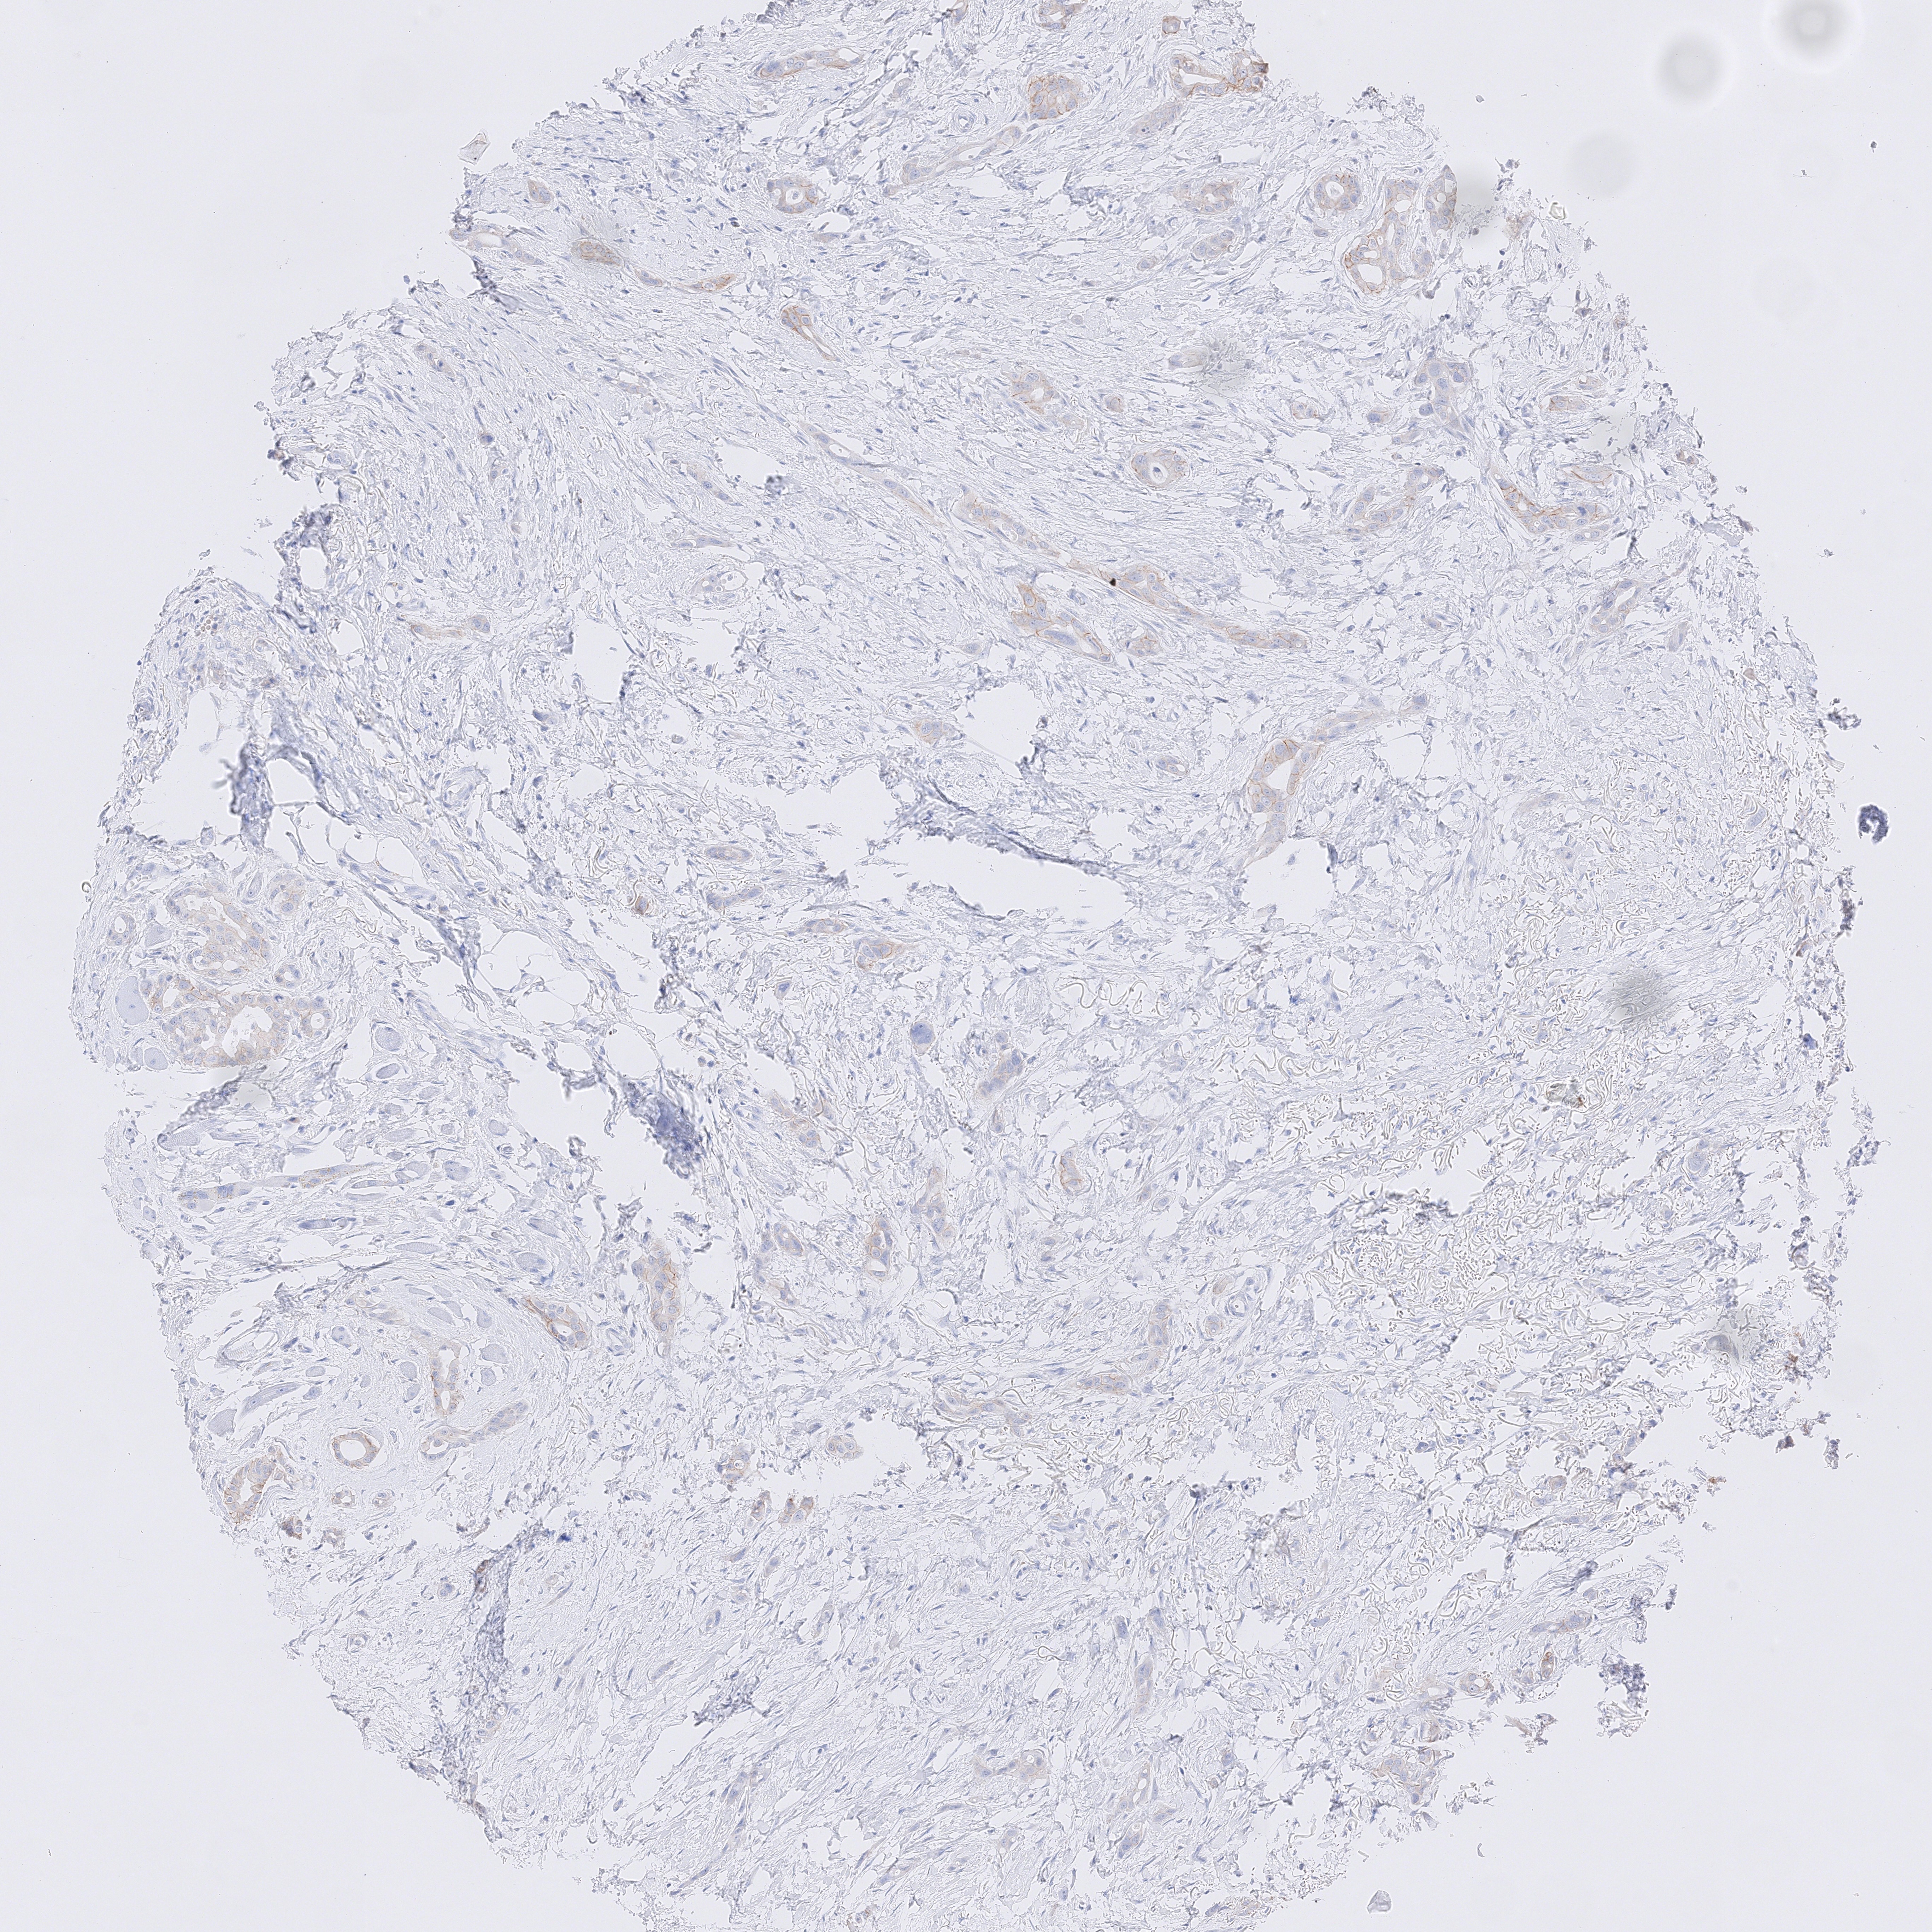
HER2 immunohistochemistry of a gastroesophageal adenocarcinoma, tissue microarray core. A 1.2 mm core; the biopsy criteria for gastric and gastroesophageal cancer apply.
HER2 status: negative